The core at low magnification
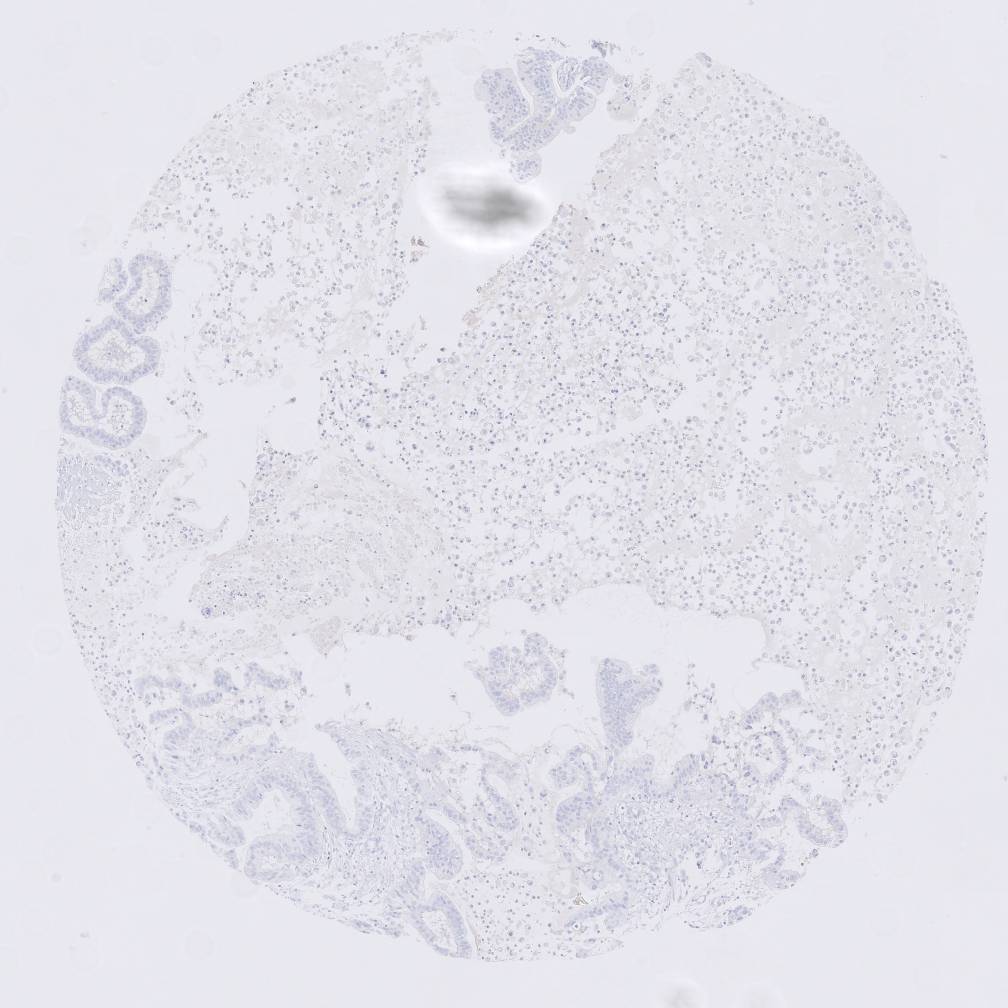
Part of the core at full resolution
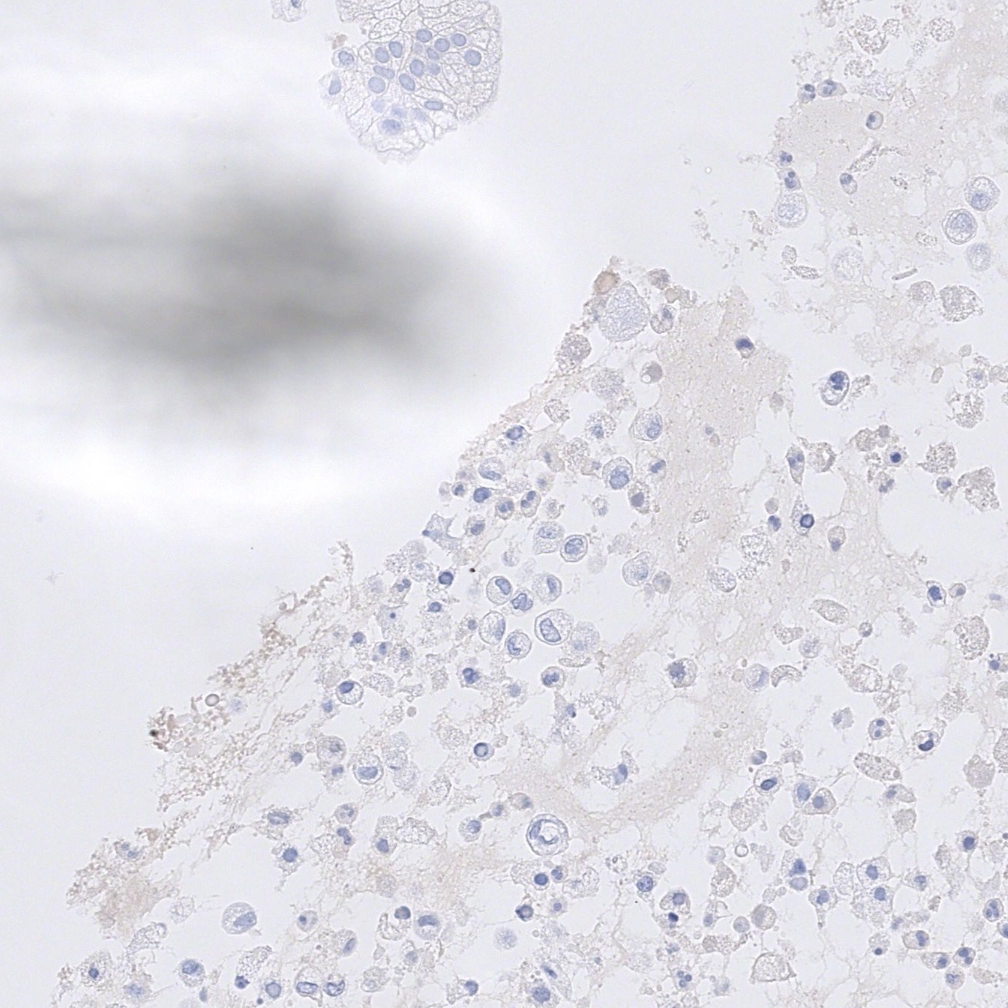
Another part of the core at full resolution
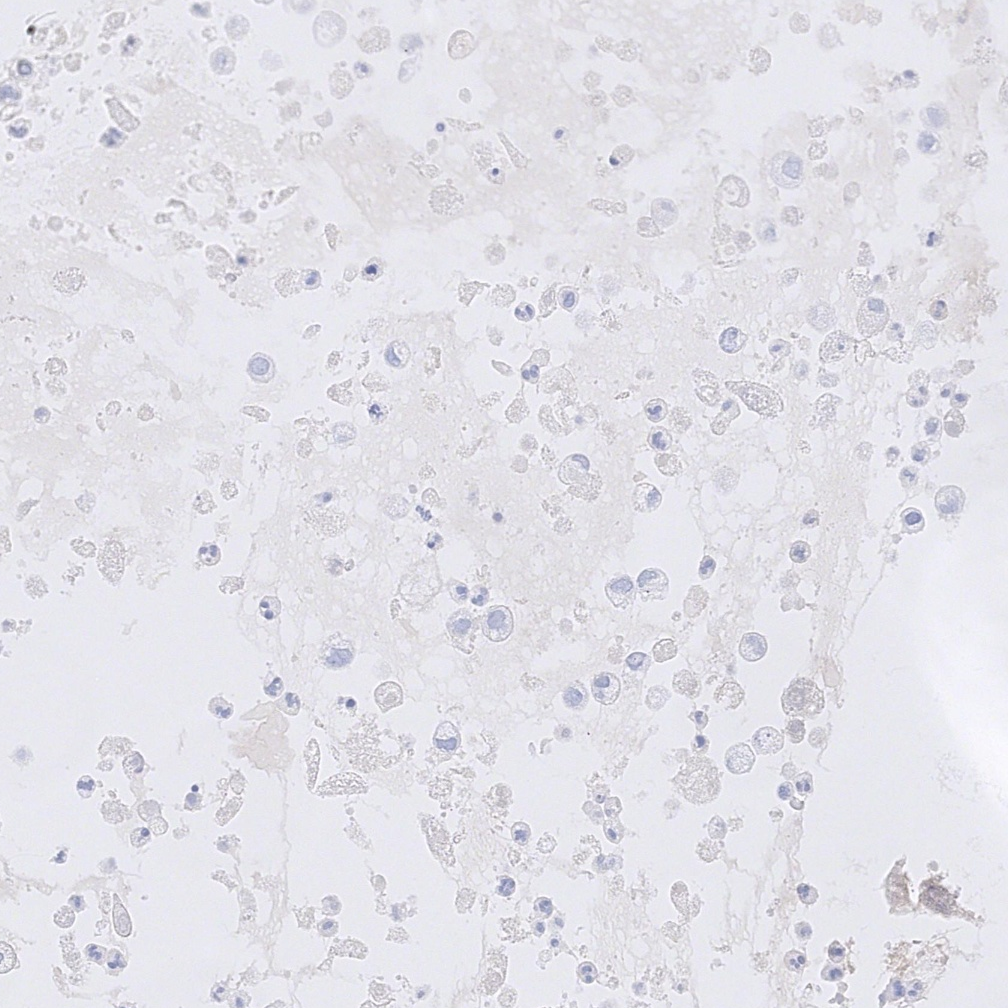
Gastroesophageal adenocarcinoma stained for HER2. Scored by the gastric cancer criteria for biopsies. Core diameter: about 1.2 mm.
HER2 status: negative